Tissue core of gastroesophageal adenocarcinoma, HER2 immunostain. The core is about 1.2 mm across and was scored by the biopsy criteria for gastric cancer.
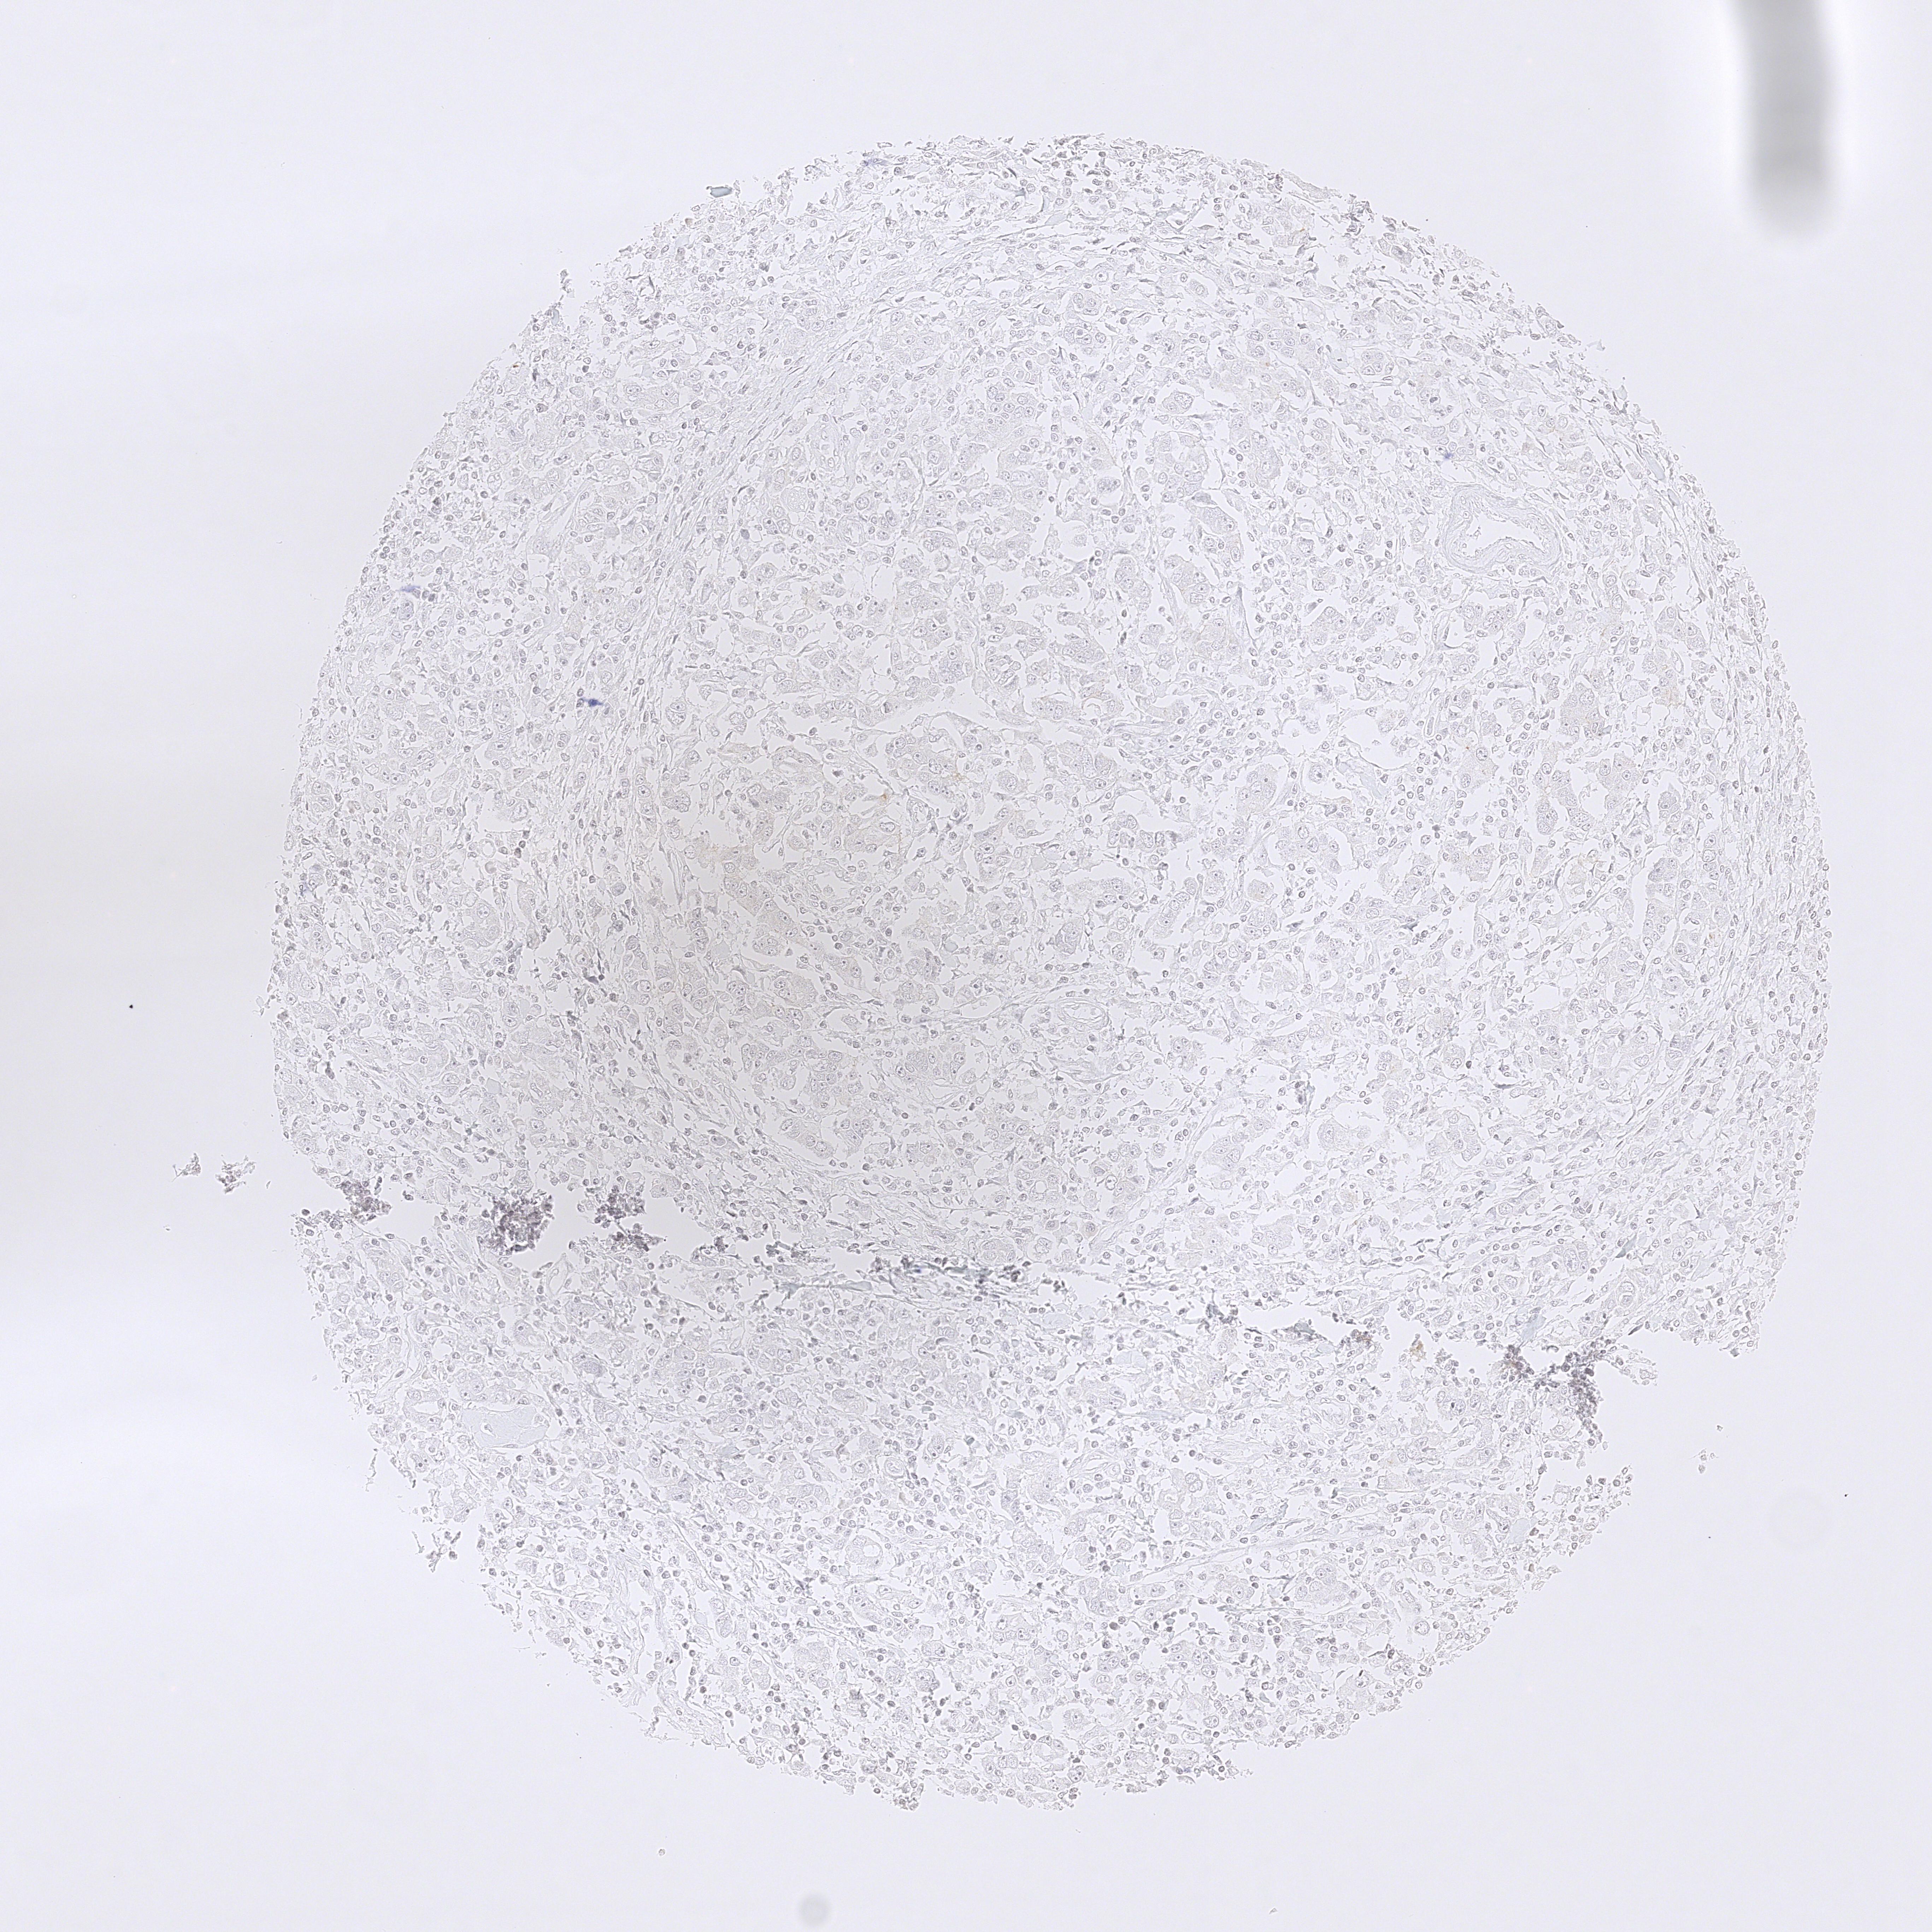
HER2 score: 0
Interpretation: negative